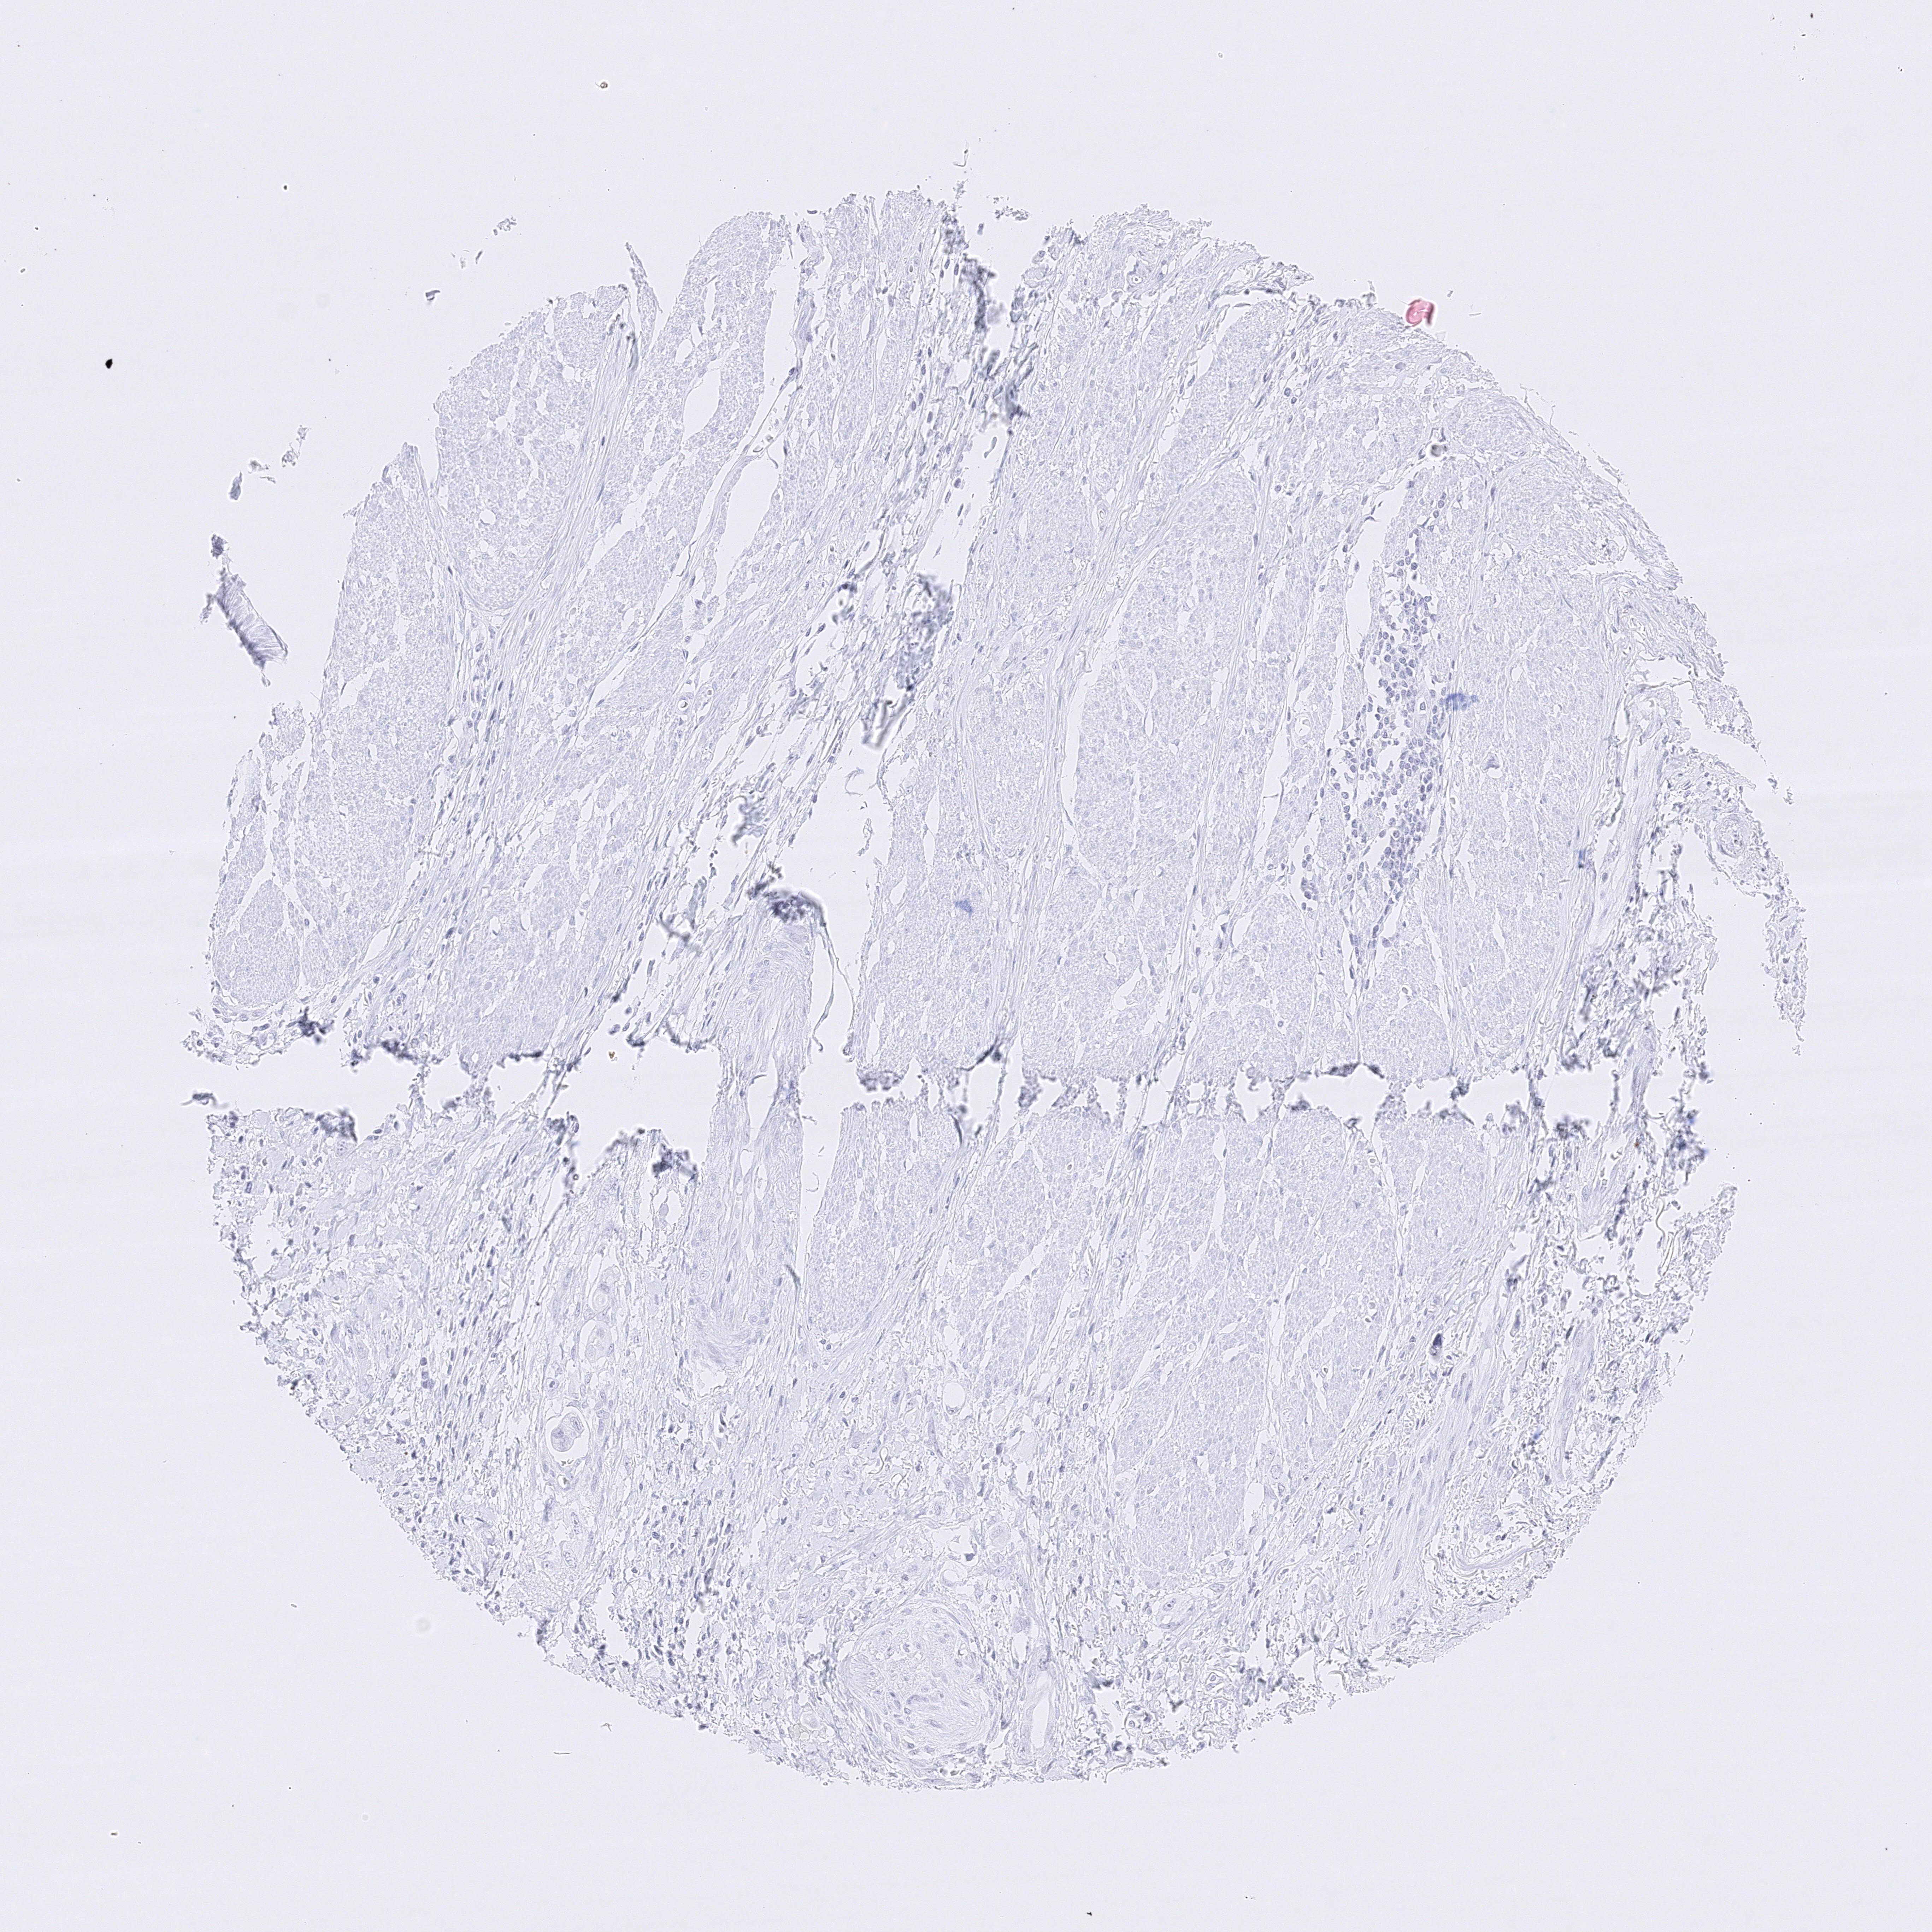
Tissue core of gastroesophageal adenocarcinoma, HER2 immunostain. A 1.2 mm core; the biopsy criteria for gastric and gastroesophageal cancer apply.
{"her2_score": "0", "interpretation": "negative"}